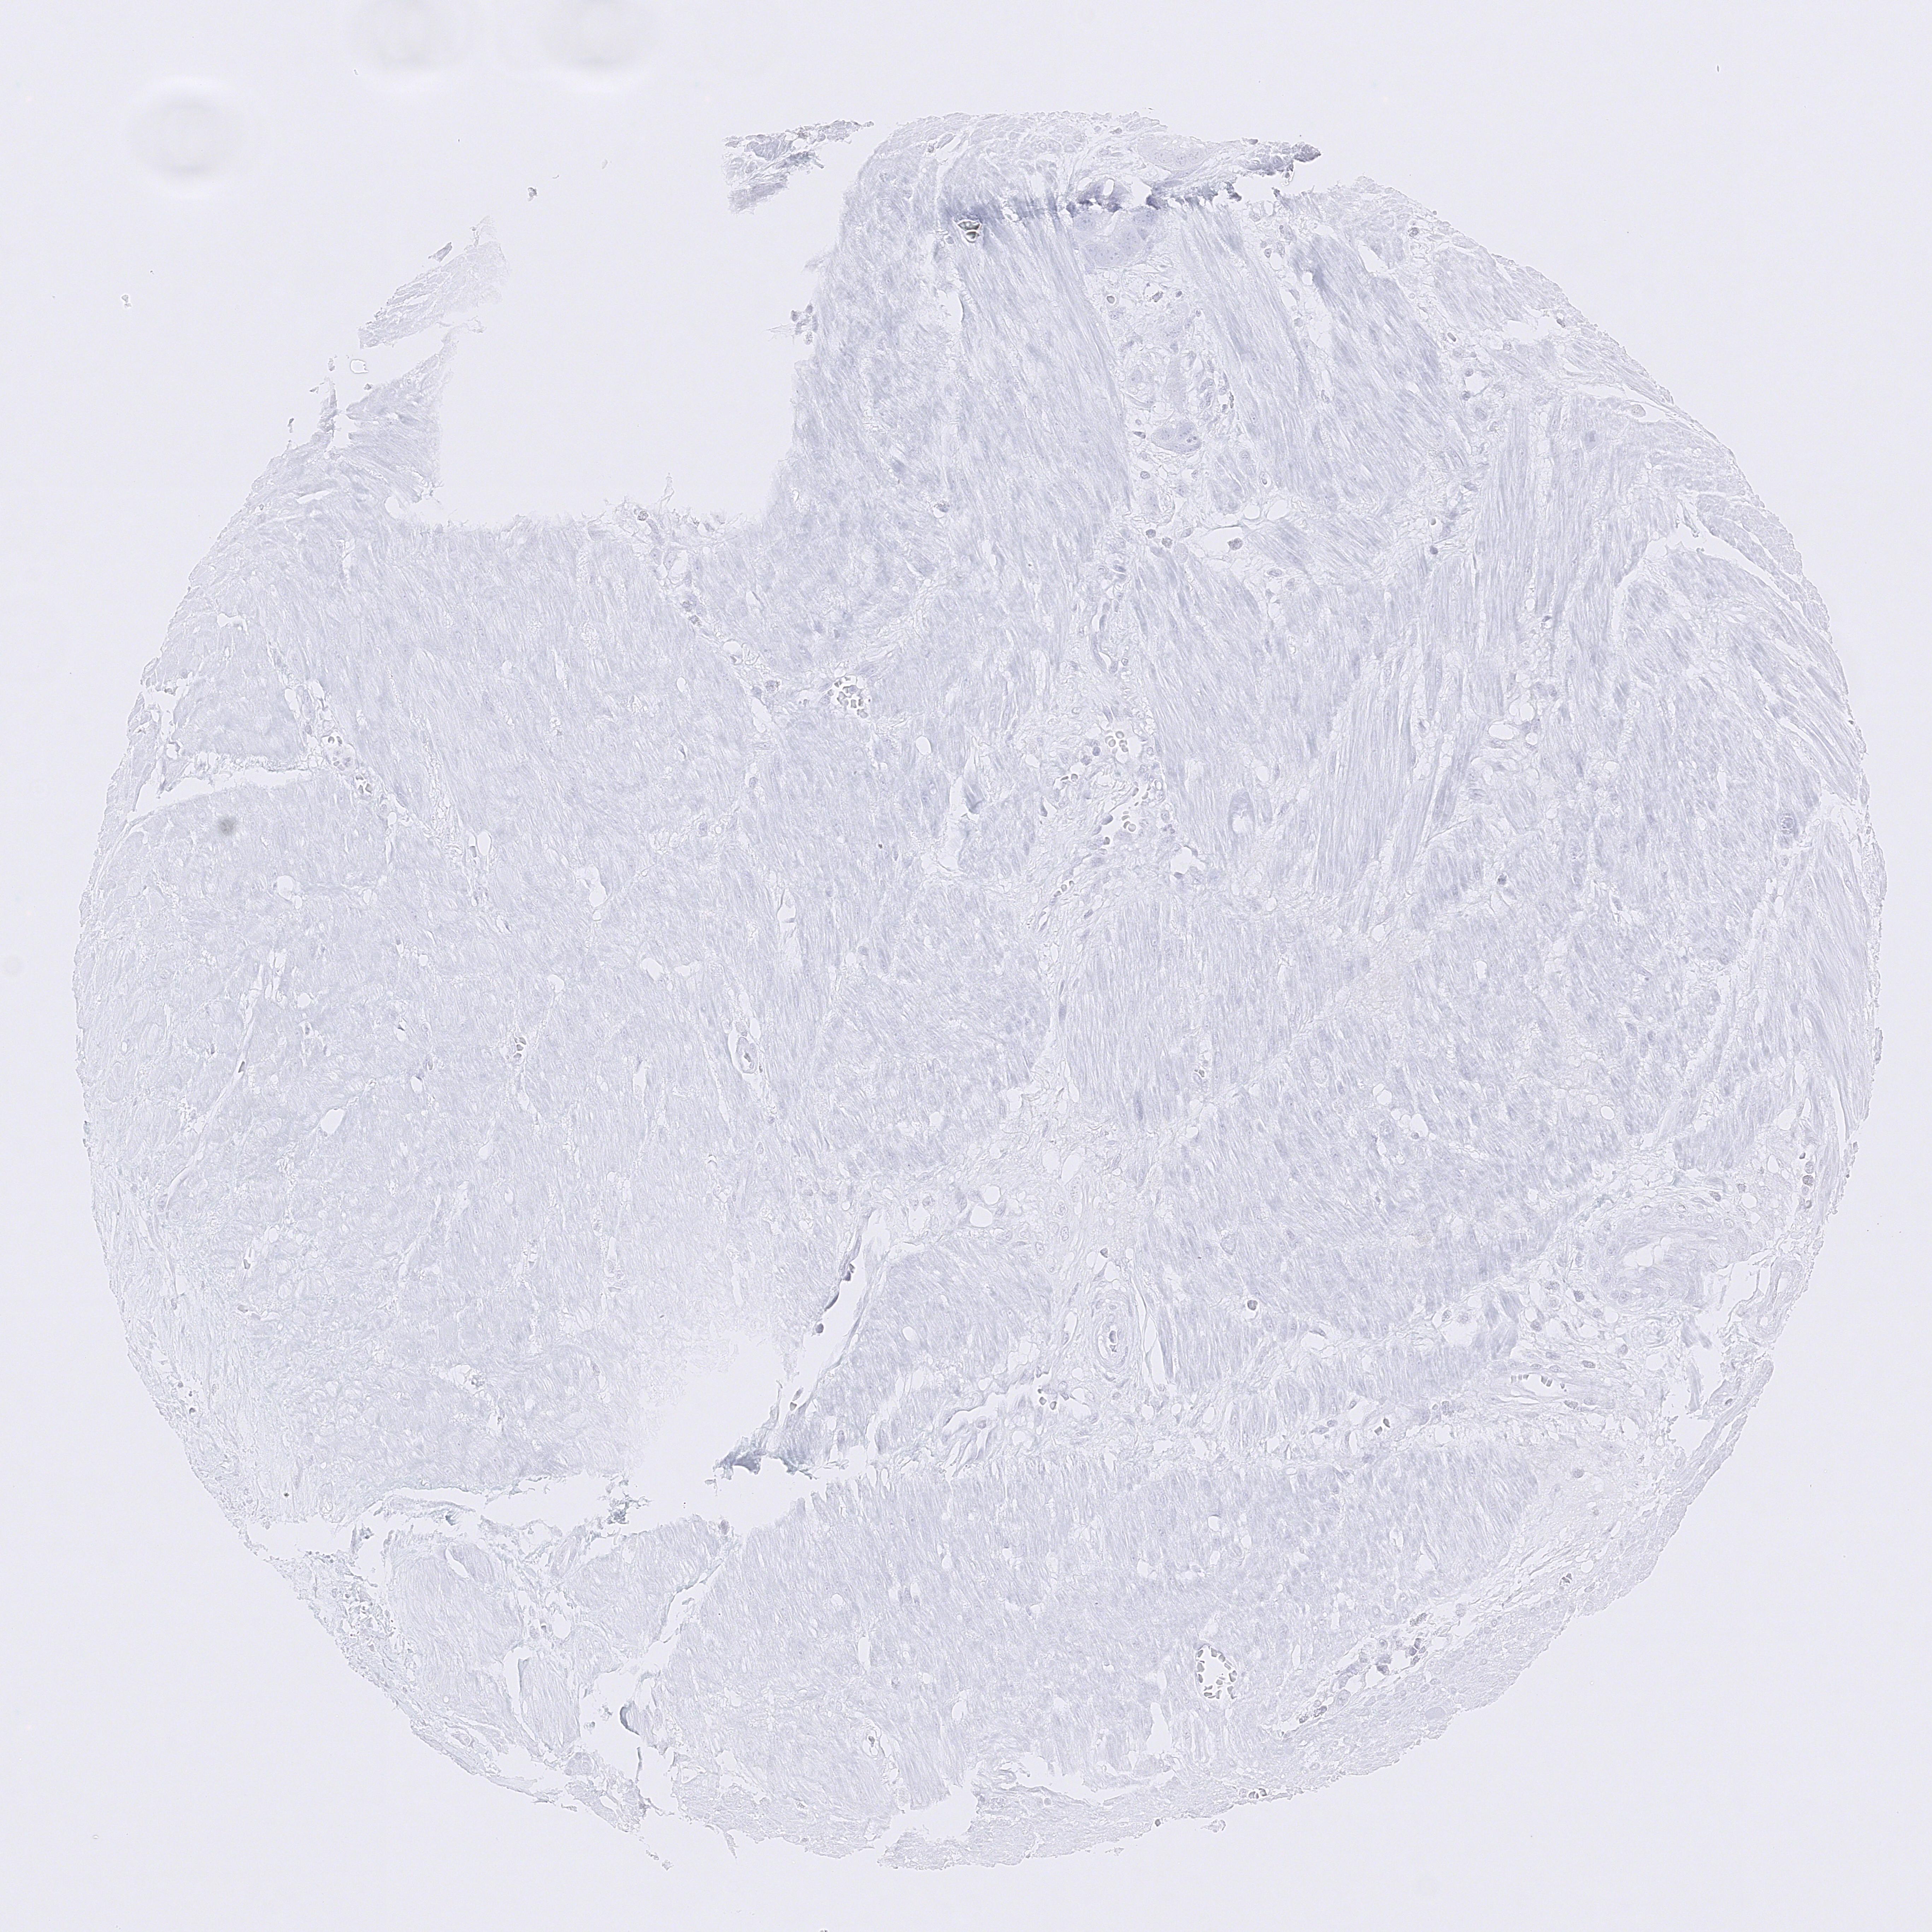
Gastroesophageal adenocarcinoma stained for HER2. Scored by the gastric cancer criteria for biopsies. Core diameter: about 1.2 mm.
{"her2_score": "0", "interpretation": "negative"}